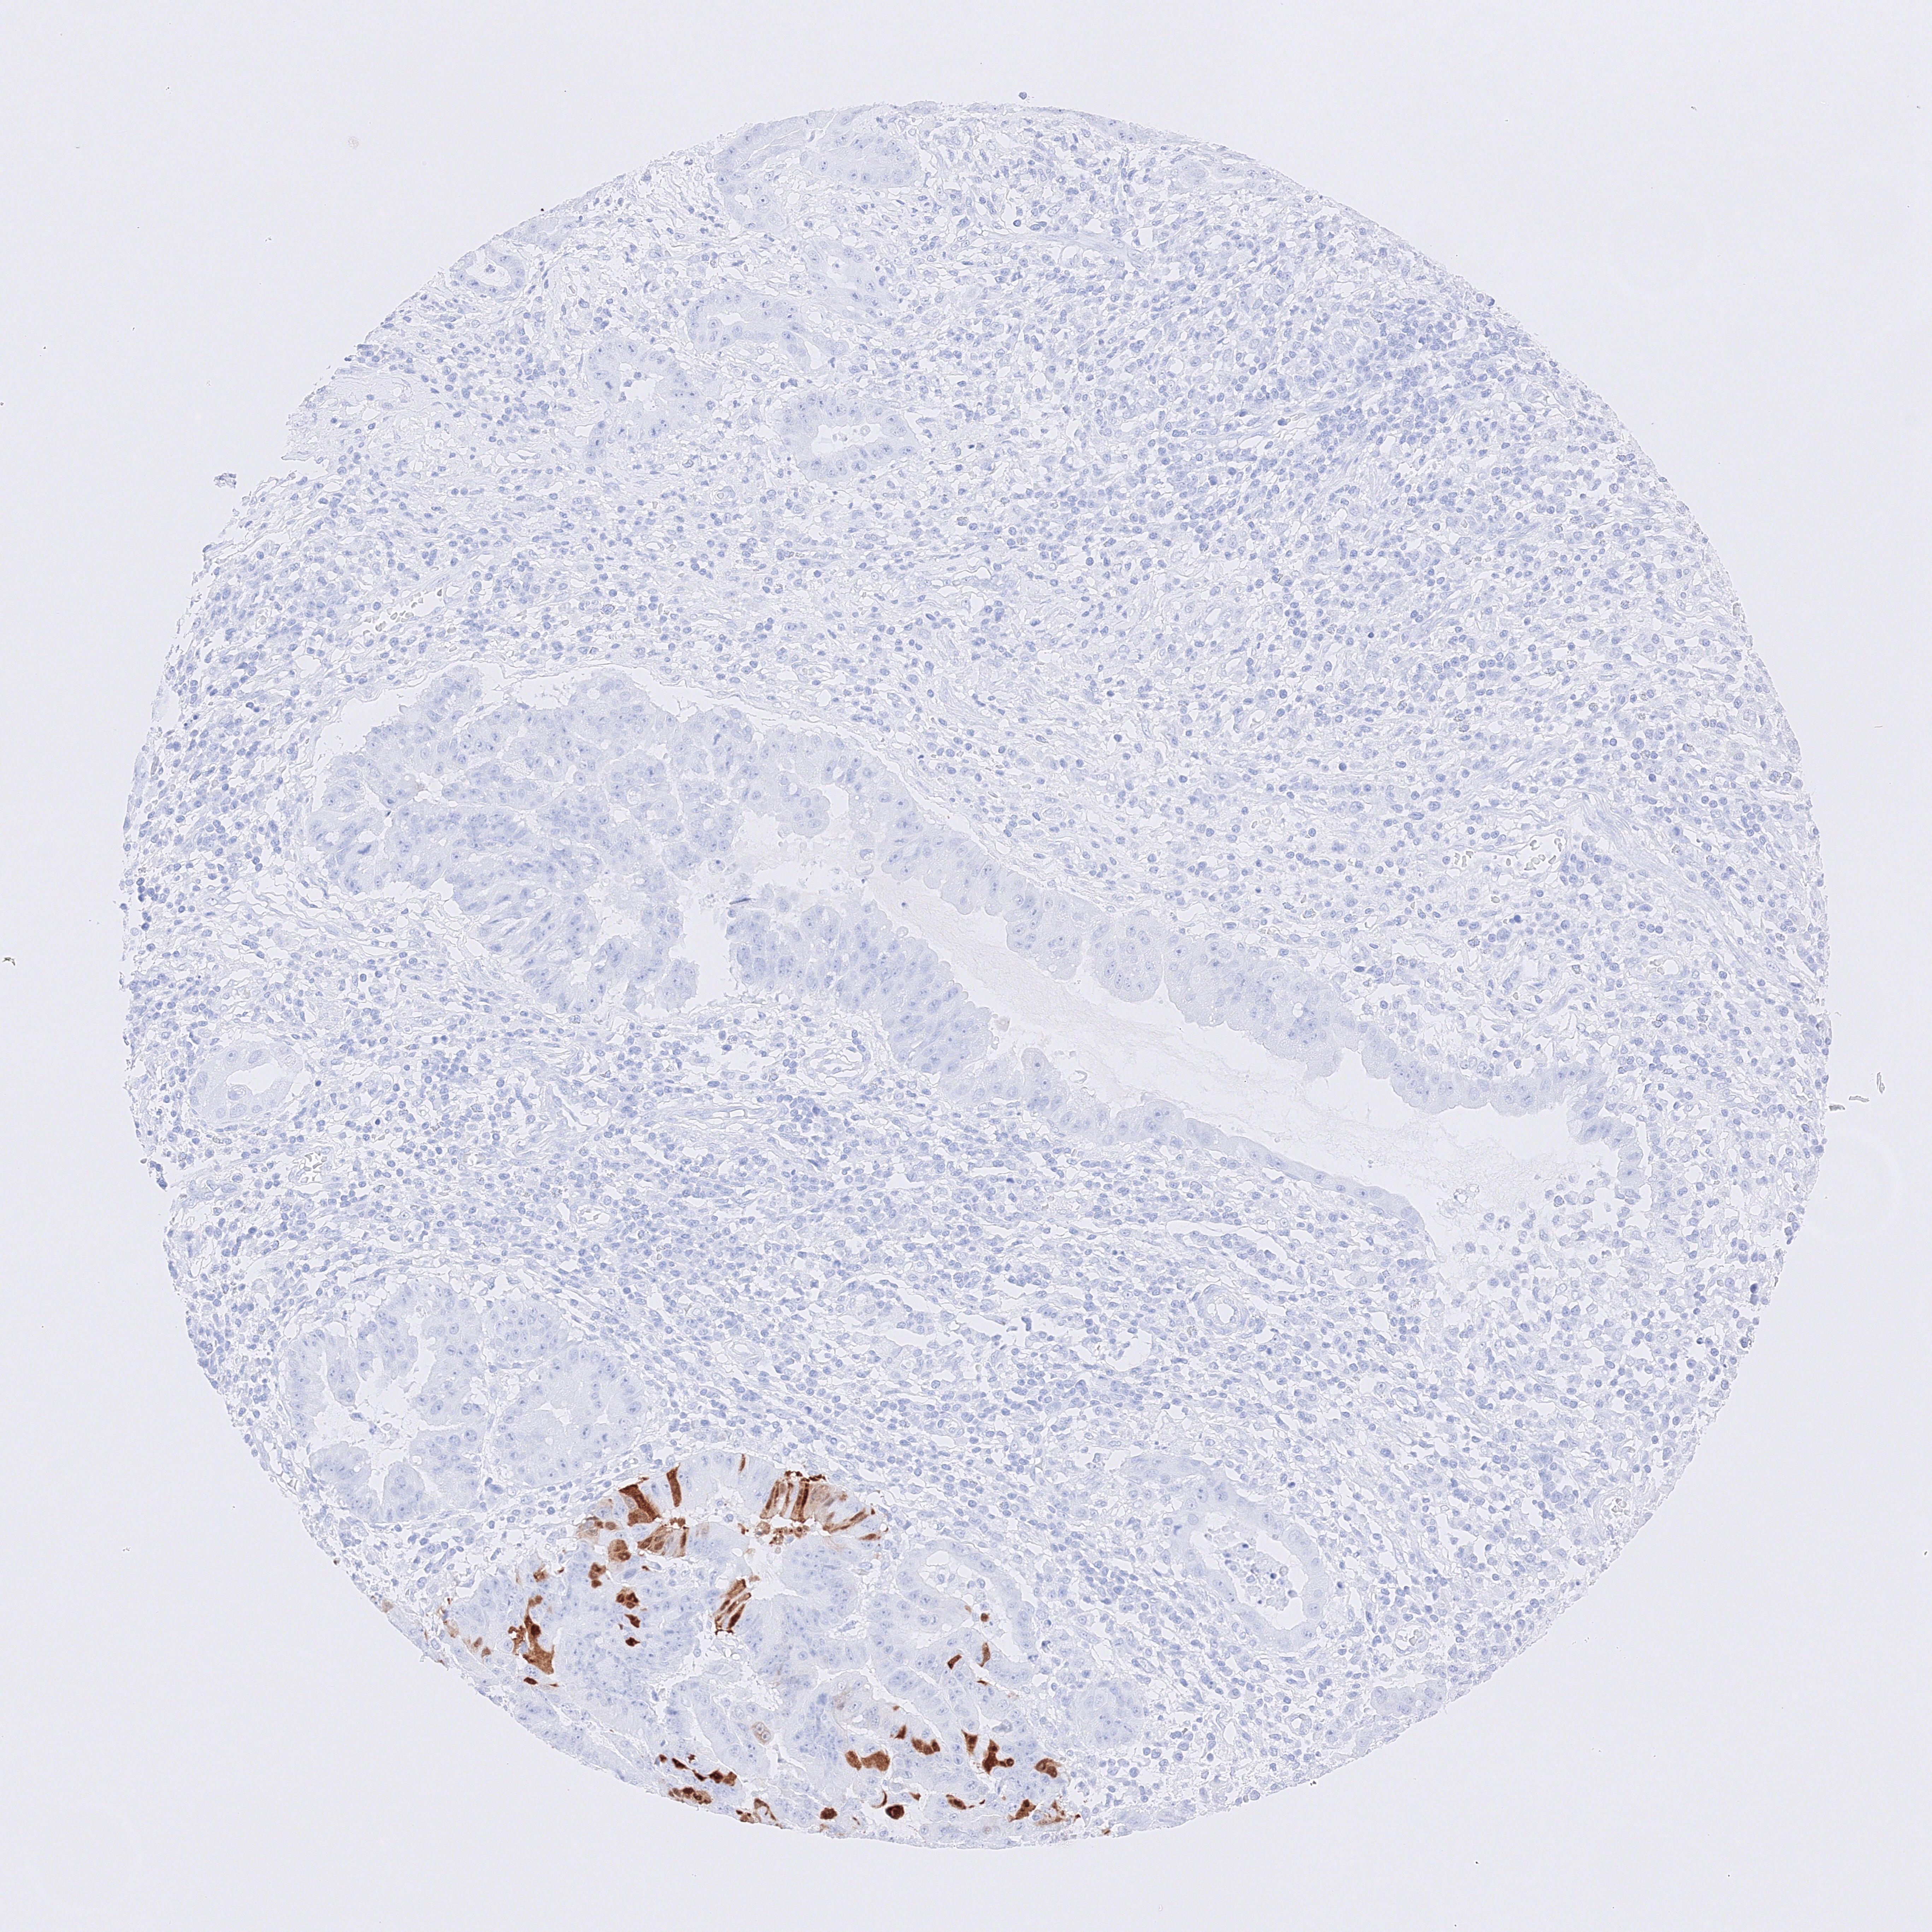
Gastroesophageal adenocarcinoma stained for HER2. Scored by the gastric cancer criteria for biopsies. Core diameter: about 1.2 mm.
Score 1+, which is negative.